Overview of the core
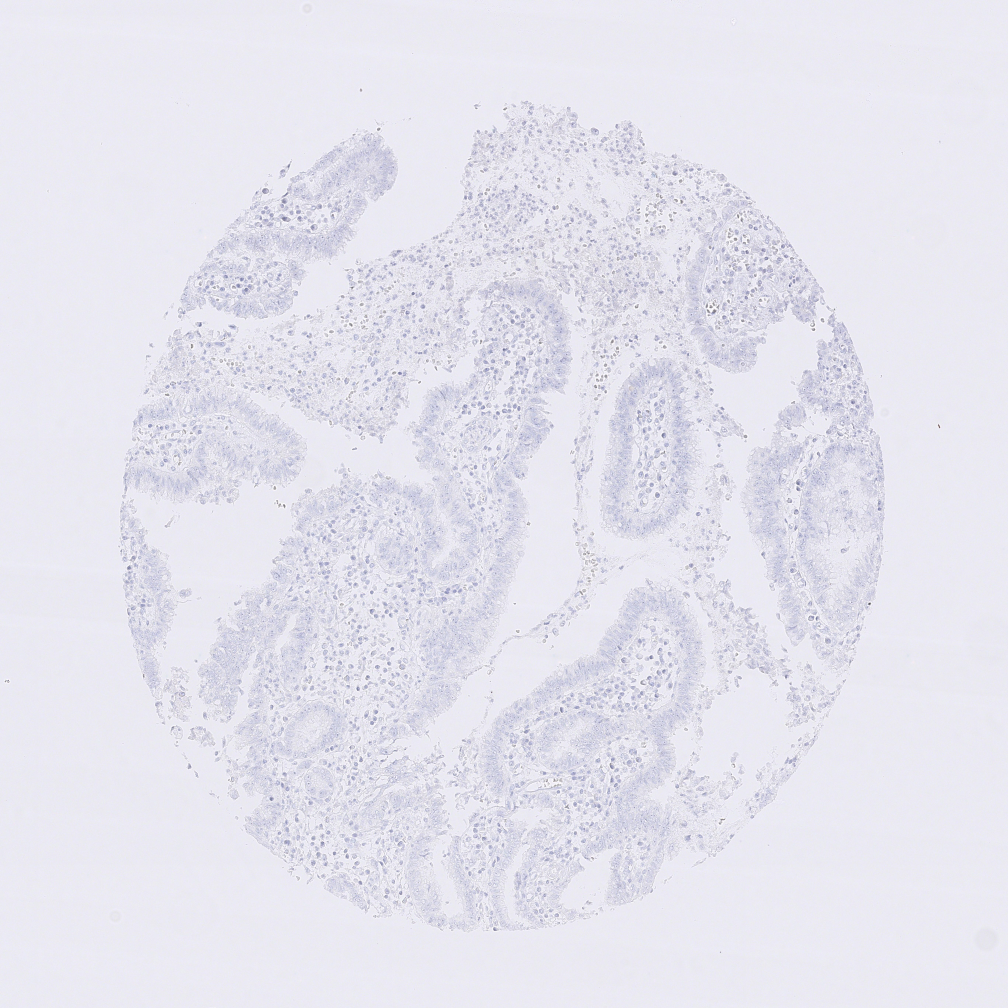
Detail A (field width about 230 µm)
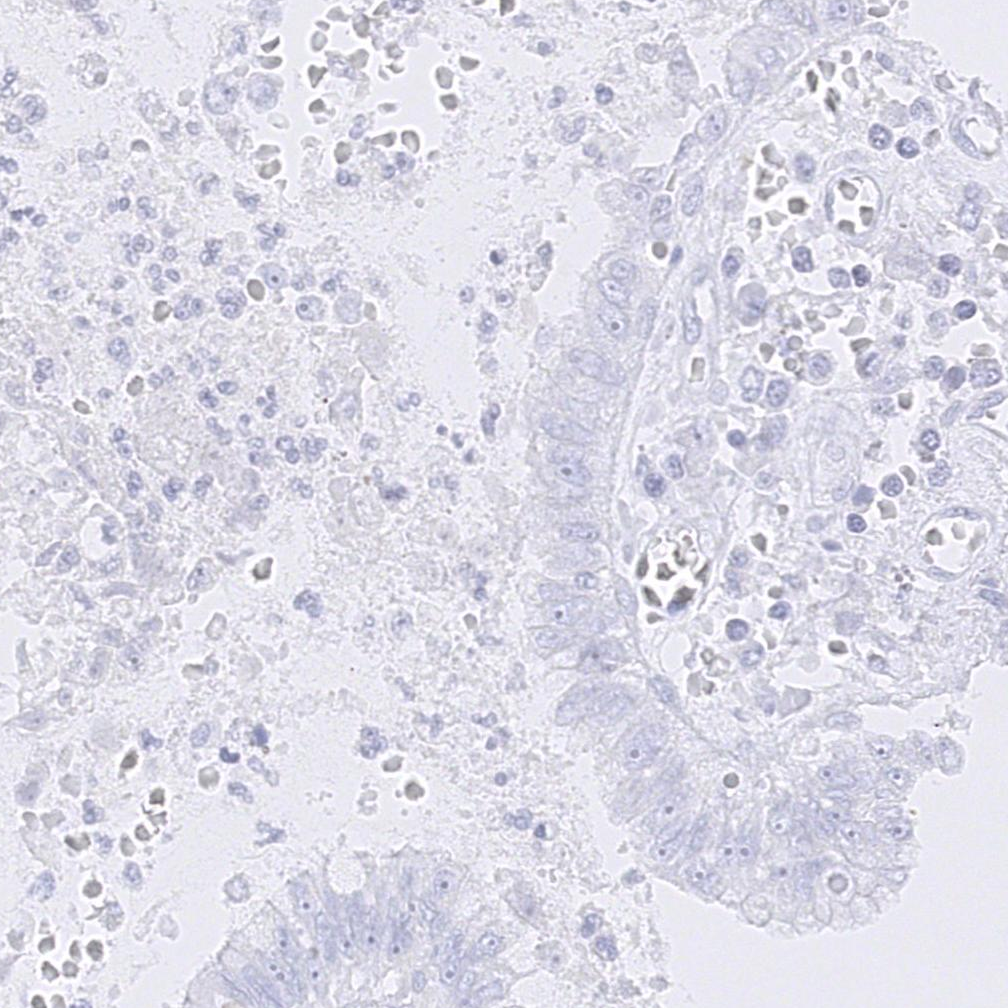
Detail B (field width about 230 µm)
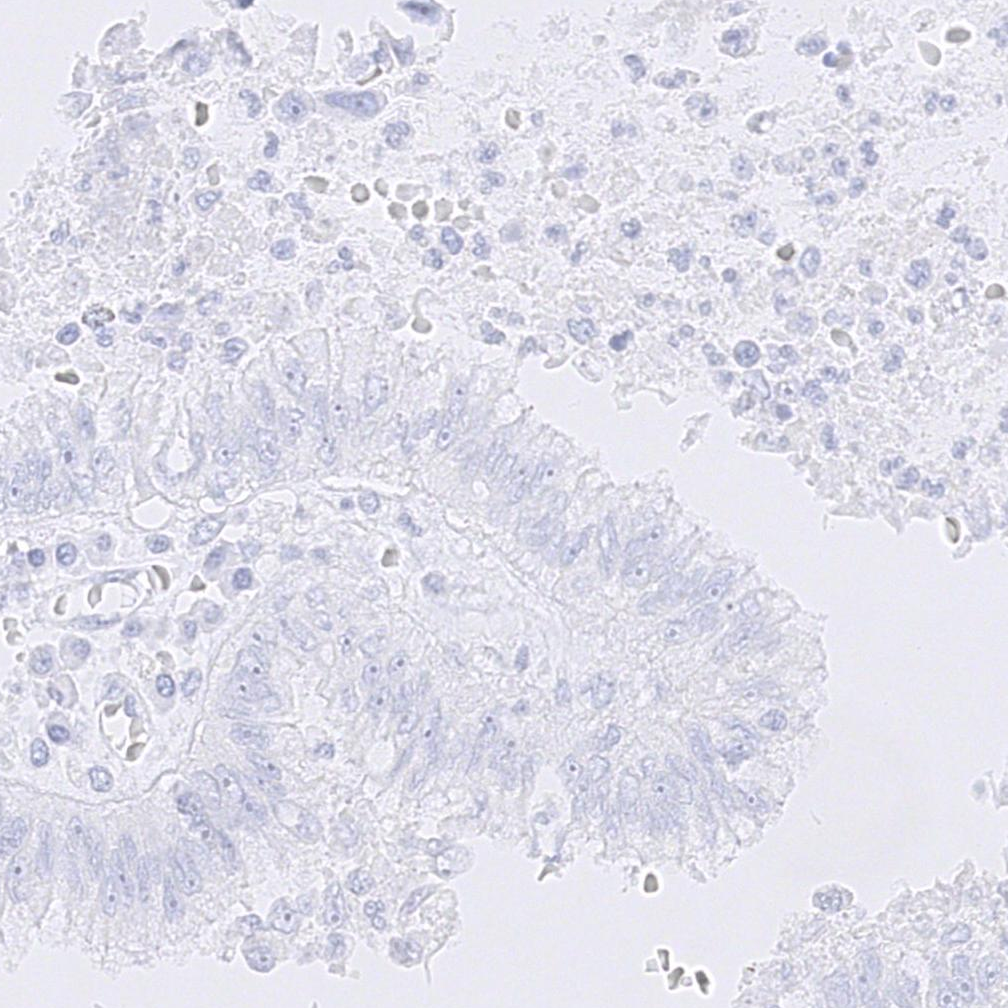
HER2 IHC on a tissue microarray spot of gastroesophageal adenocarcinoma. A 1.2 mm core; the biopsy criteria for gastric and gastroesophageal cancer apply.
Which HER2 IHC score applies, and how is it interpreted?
HER2 IHC score: 0, negative. This score means no group of 5 or more tumor cells with membrane staining.